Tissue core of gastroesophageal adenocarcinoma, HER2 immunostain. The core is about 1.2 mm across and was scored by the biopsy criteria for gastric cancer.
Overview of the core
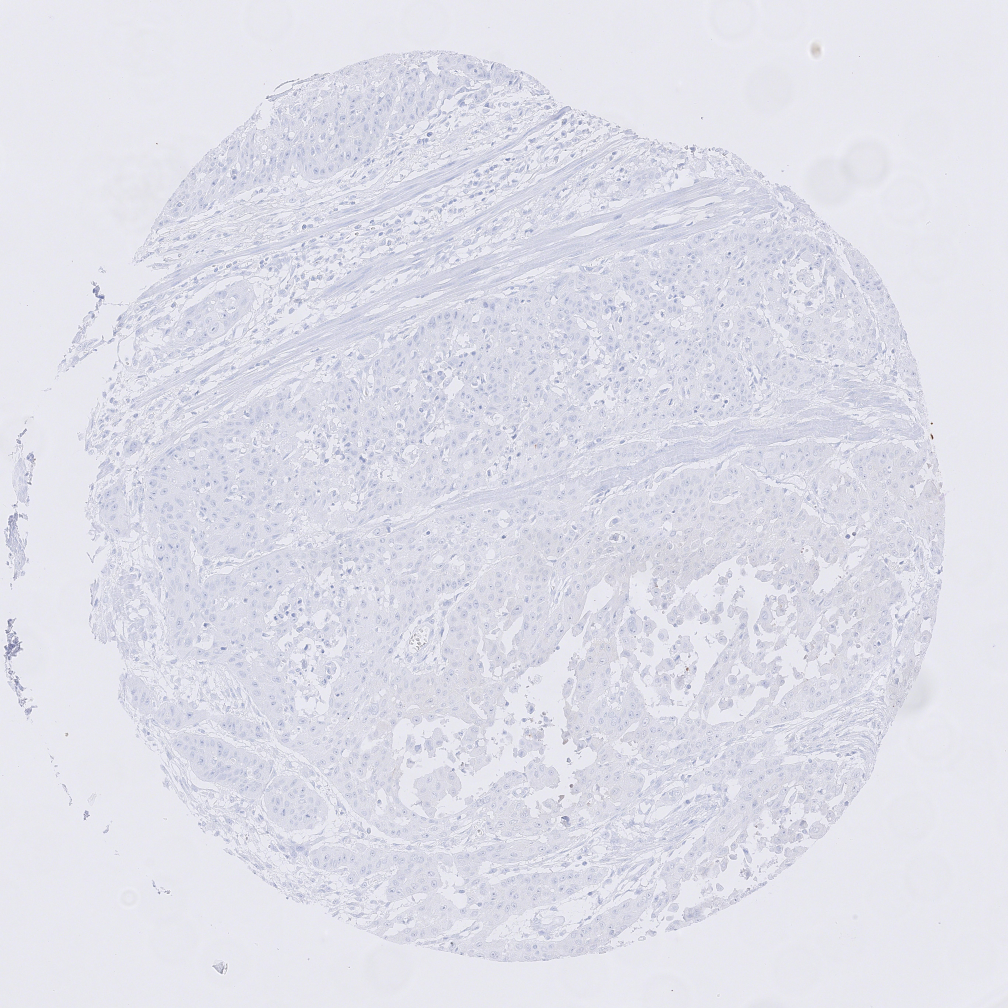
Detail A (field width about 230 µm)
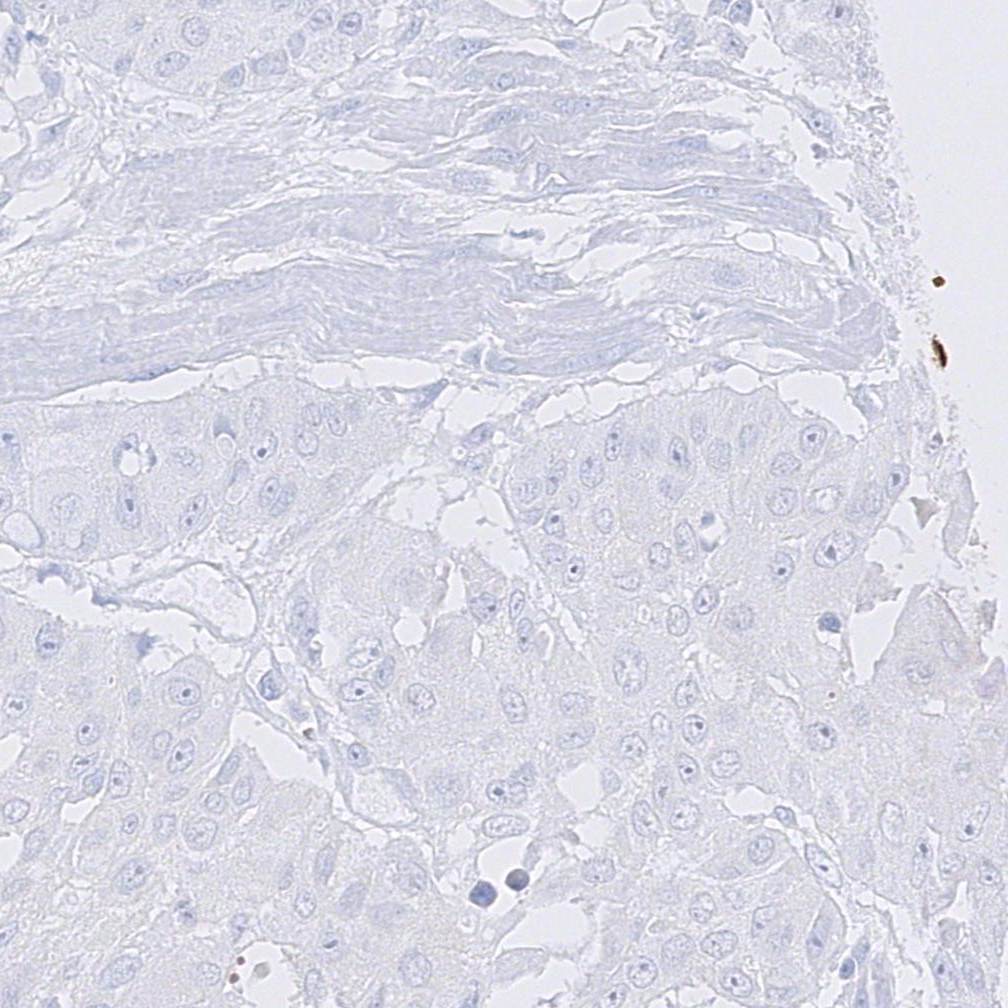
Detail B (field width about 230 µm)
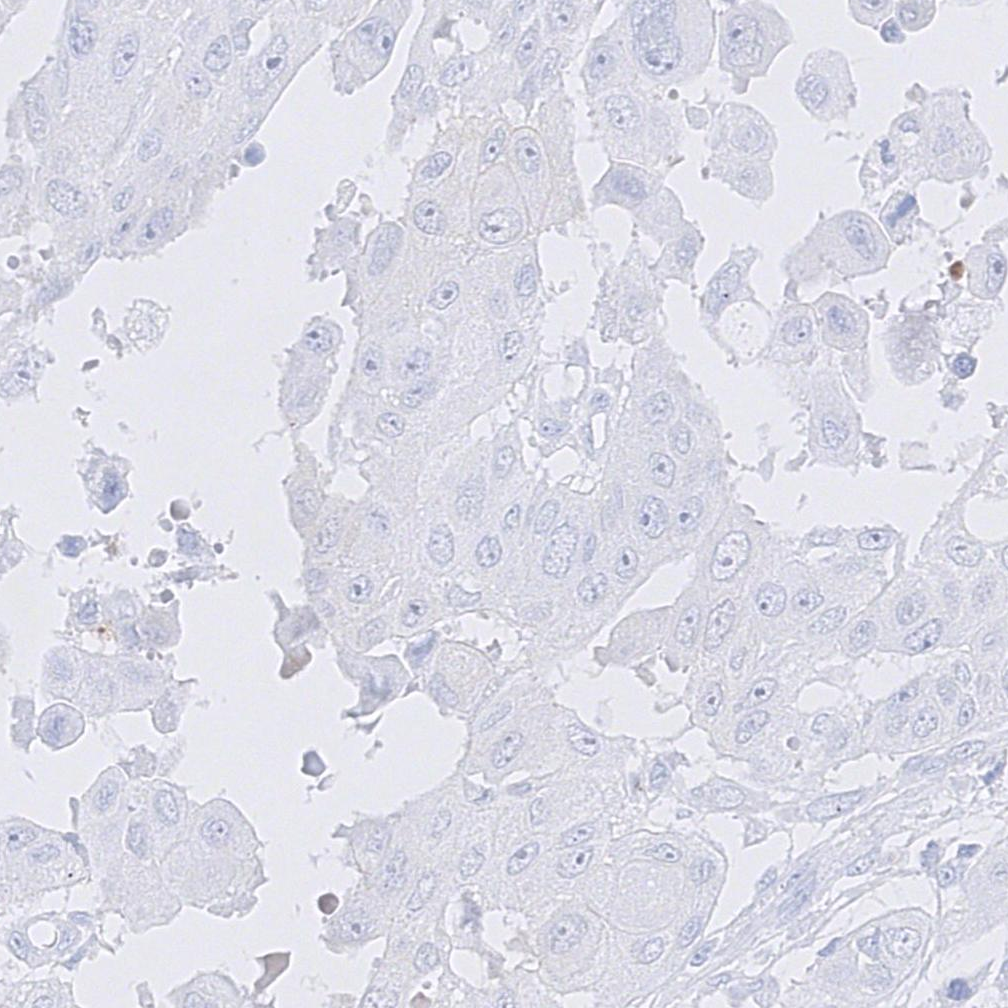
This core's HER2 status is negative.